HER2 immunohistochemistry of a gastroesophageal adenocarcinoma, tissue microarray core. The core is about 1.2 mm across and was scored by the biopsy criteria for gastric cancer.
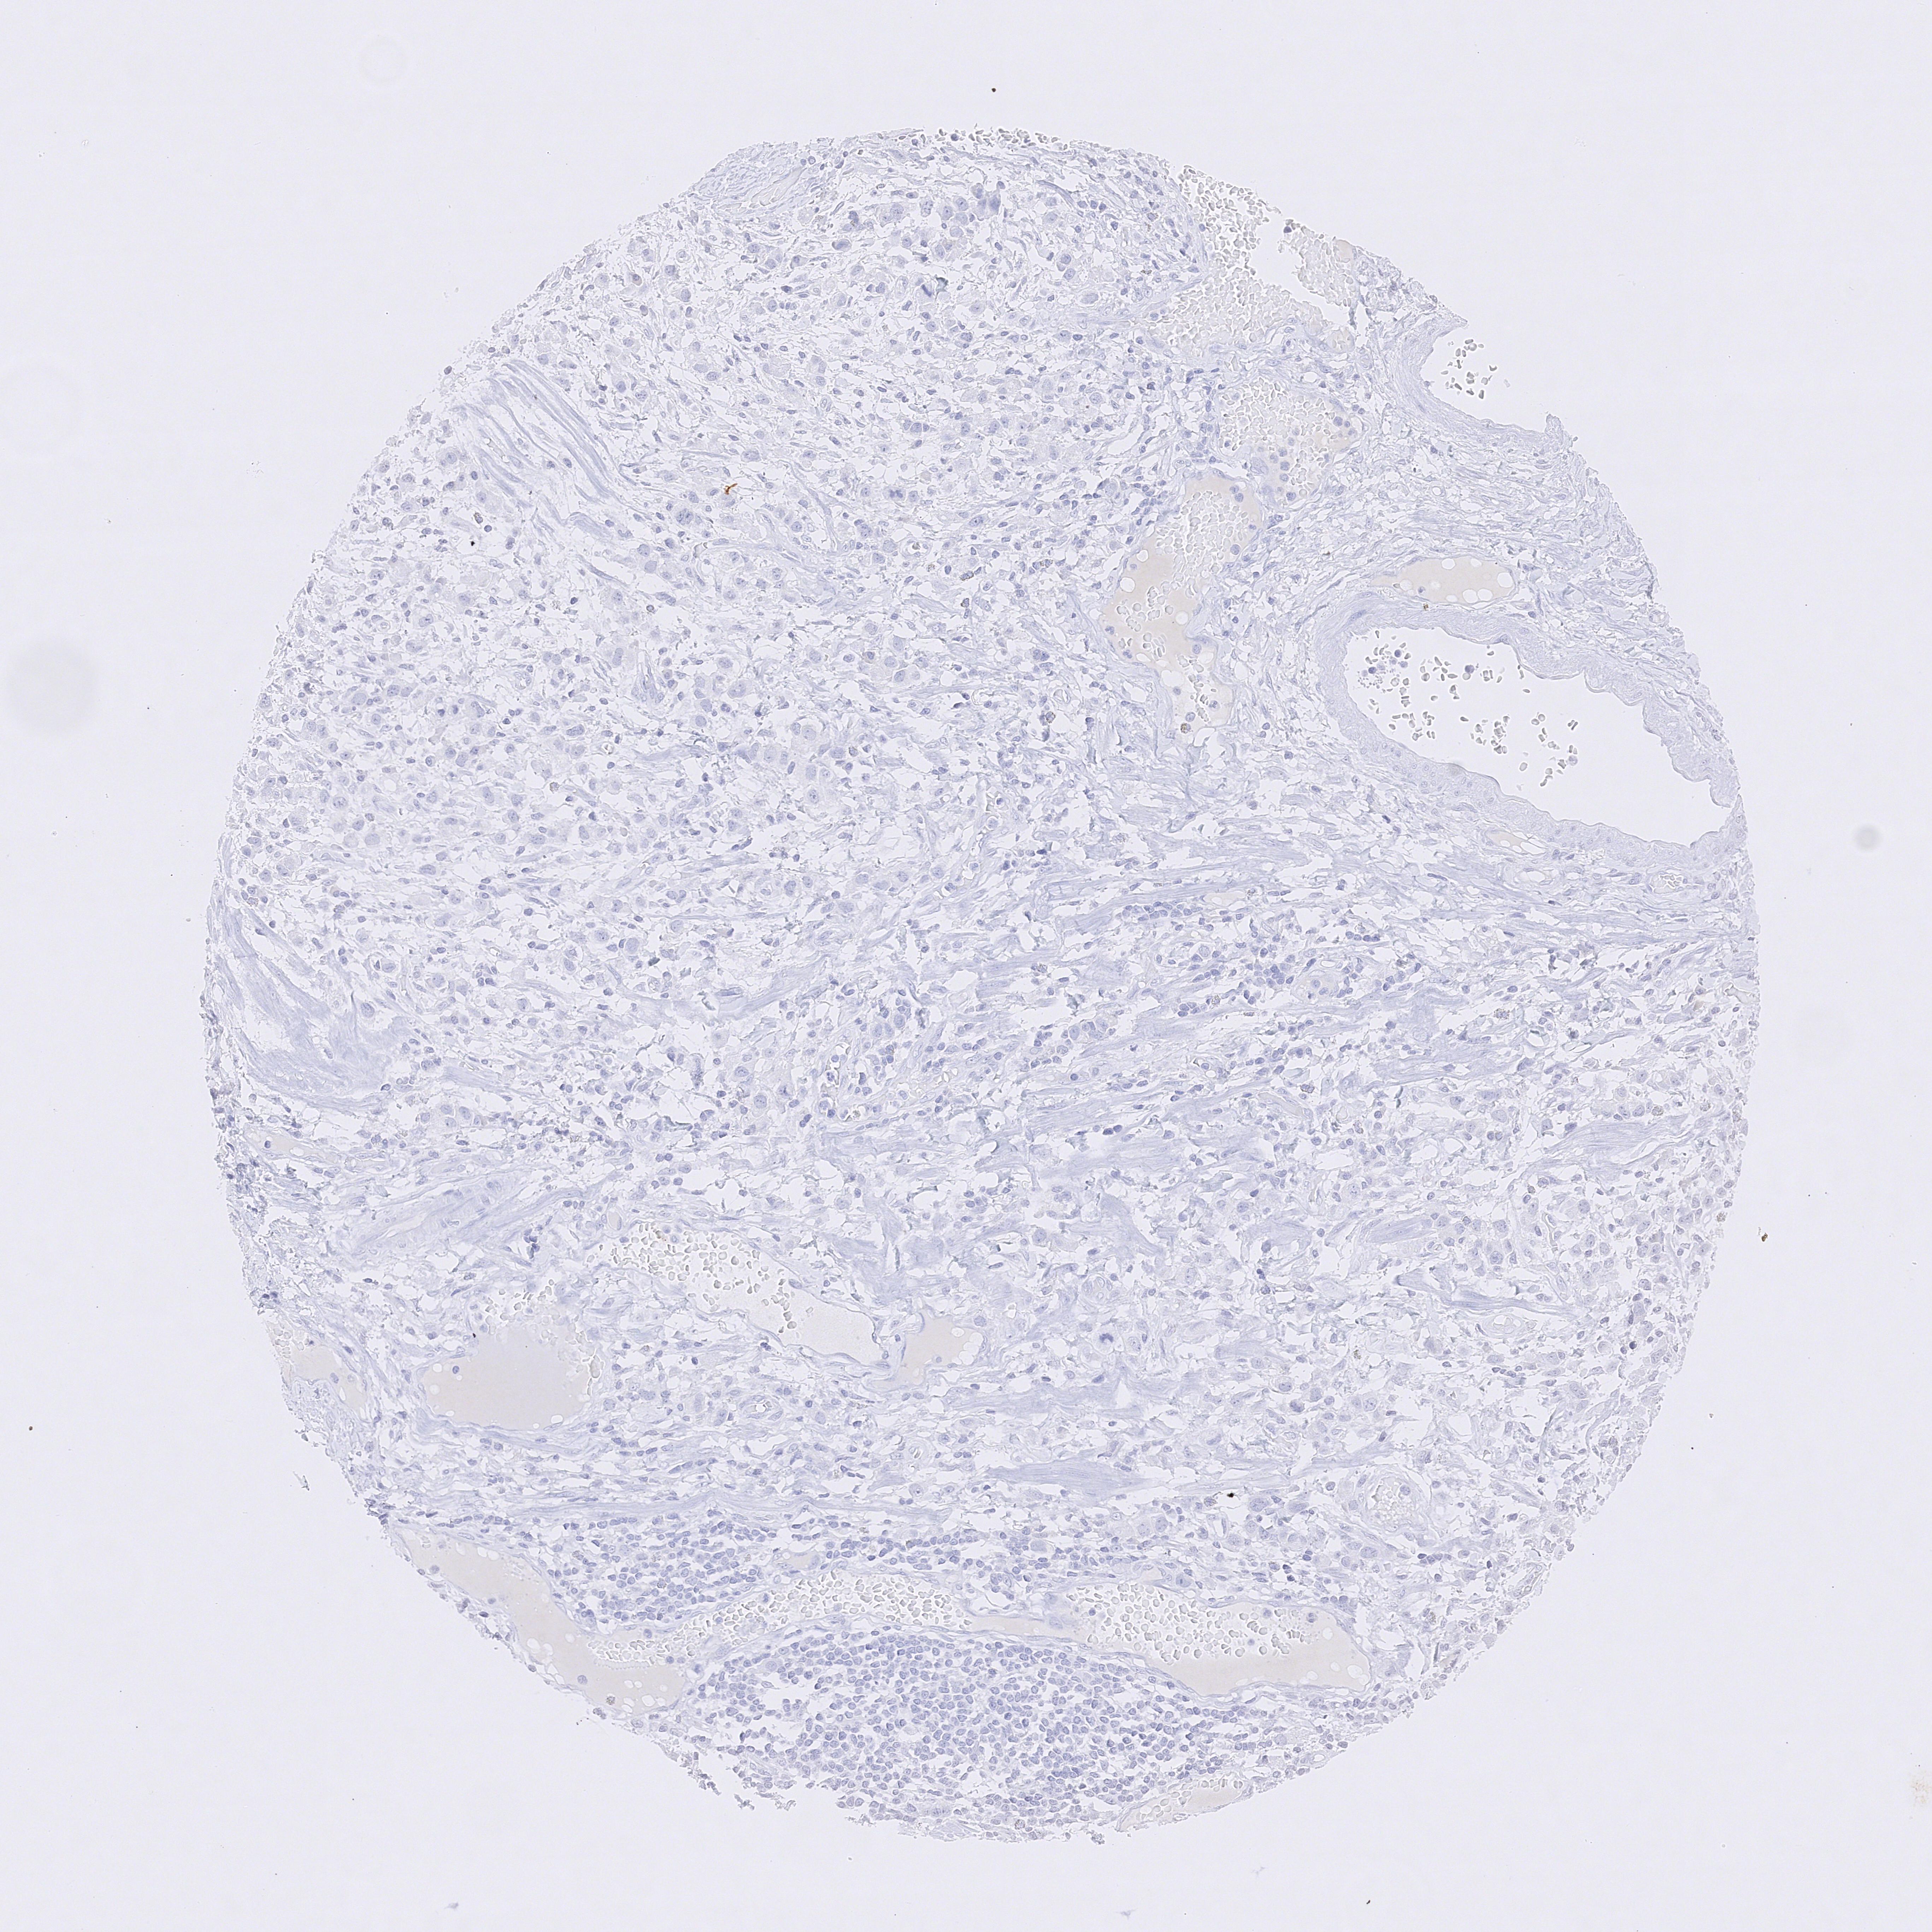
HER2 IHC score: 0, negative. This score means no group of 5 or more tumor cells with membrane staining.